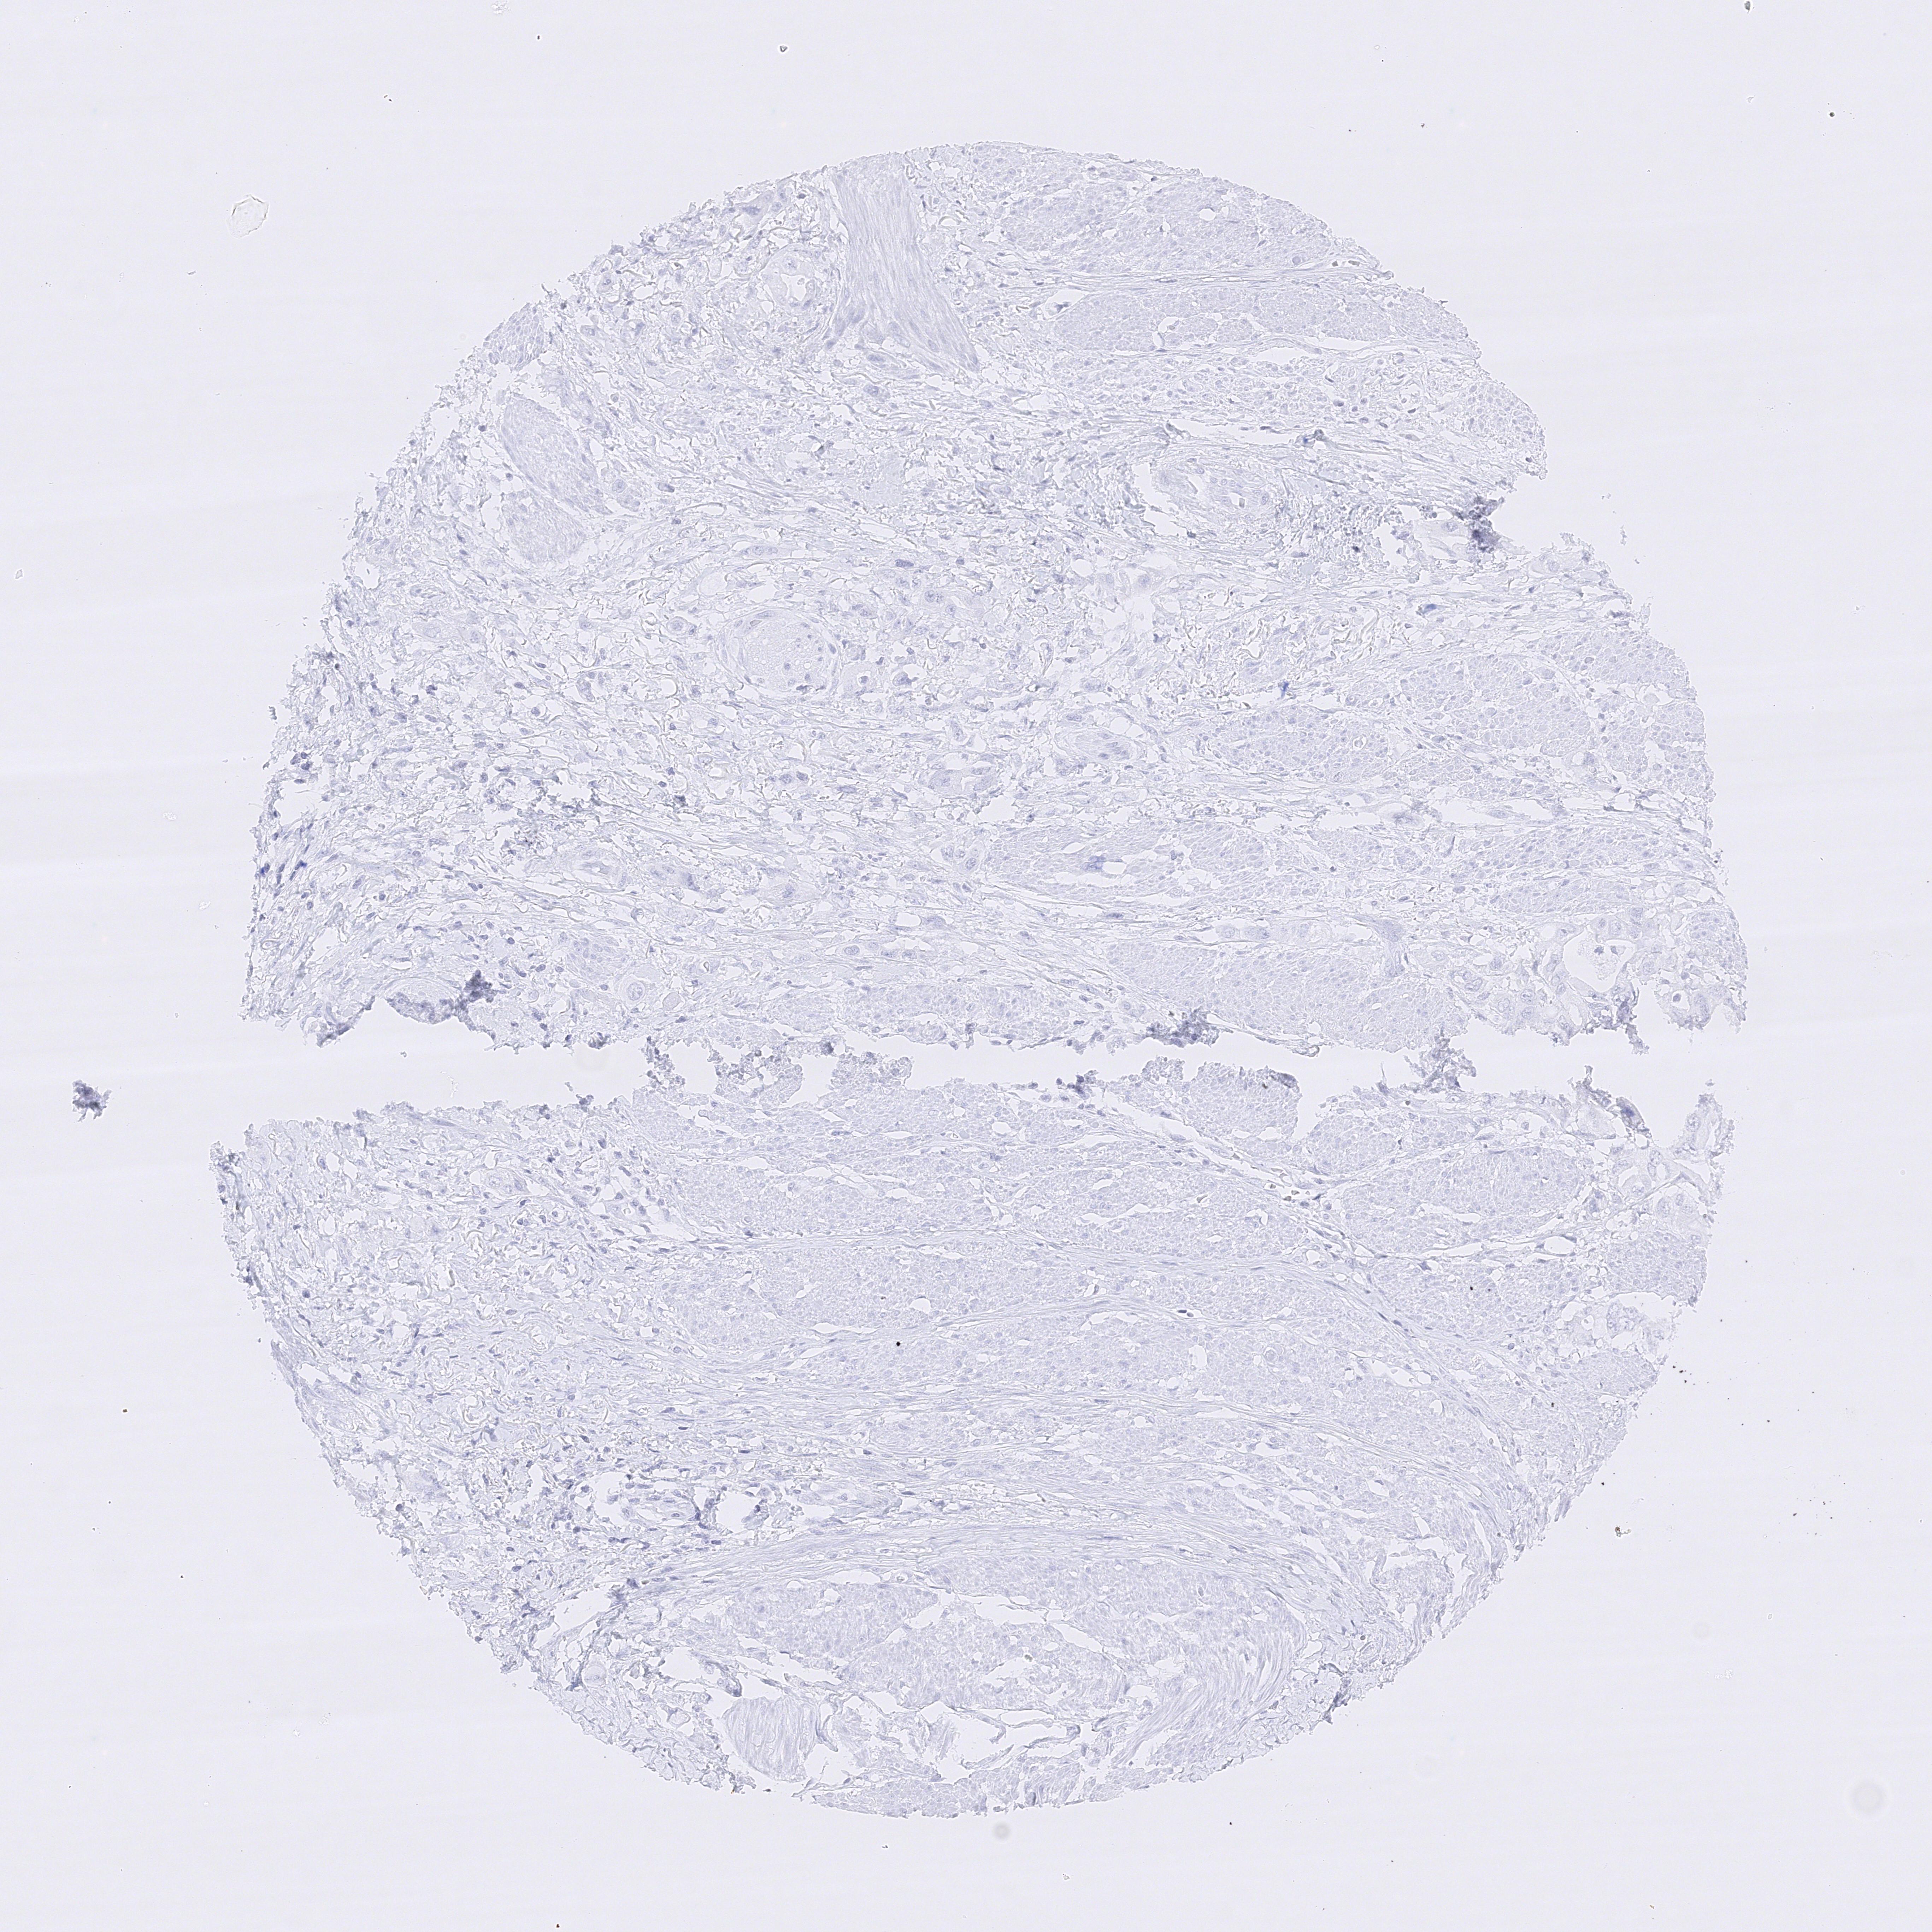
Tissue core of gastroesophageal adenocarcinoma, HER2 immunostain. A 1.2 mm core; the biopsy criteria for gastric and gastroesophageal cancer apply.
IHC score 0, negative.